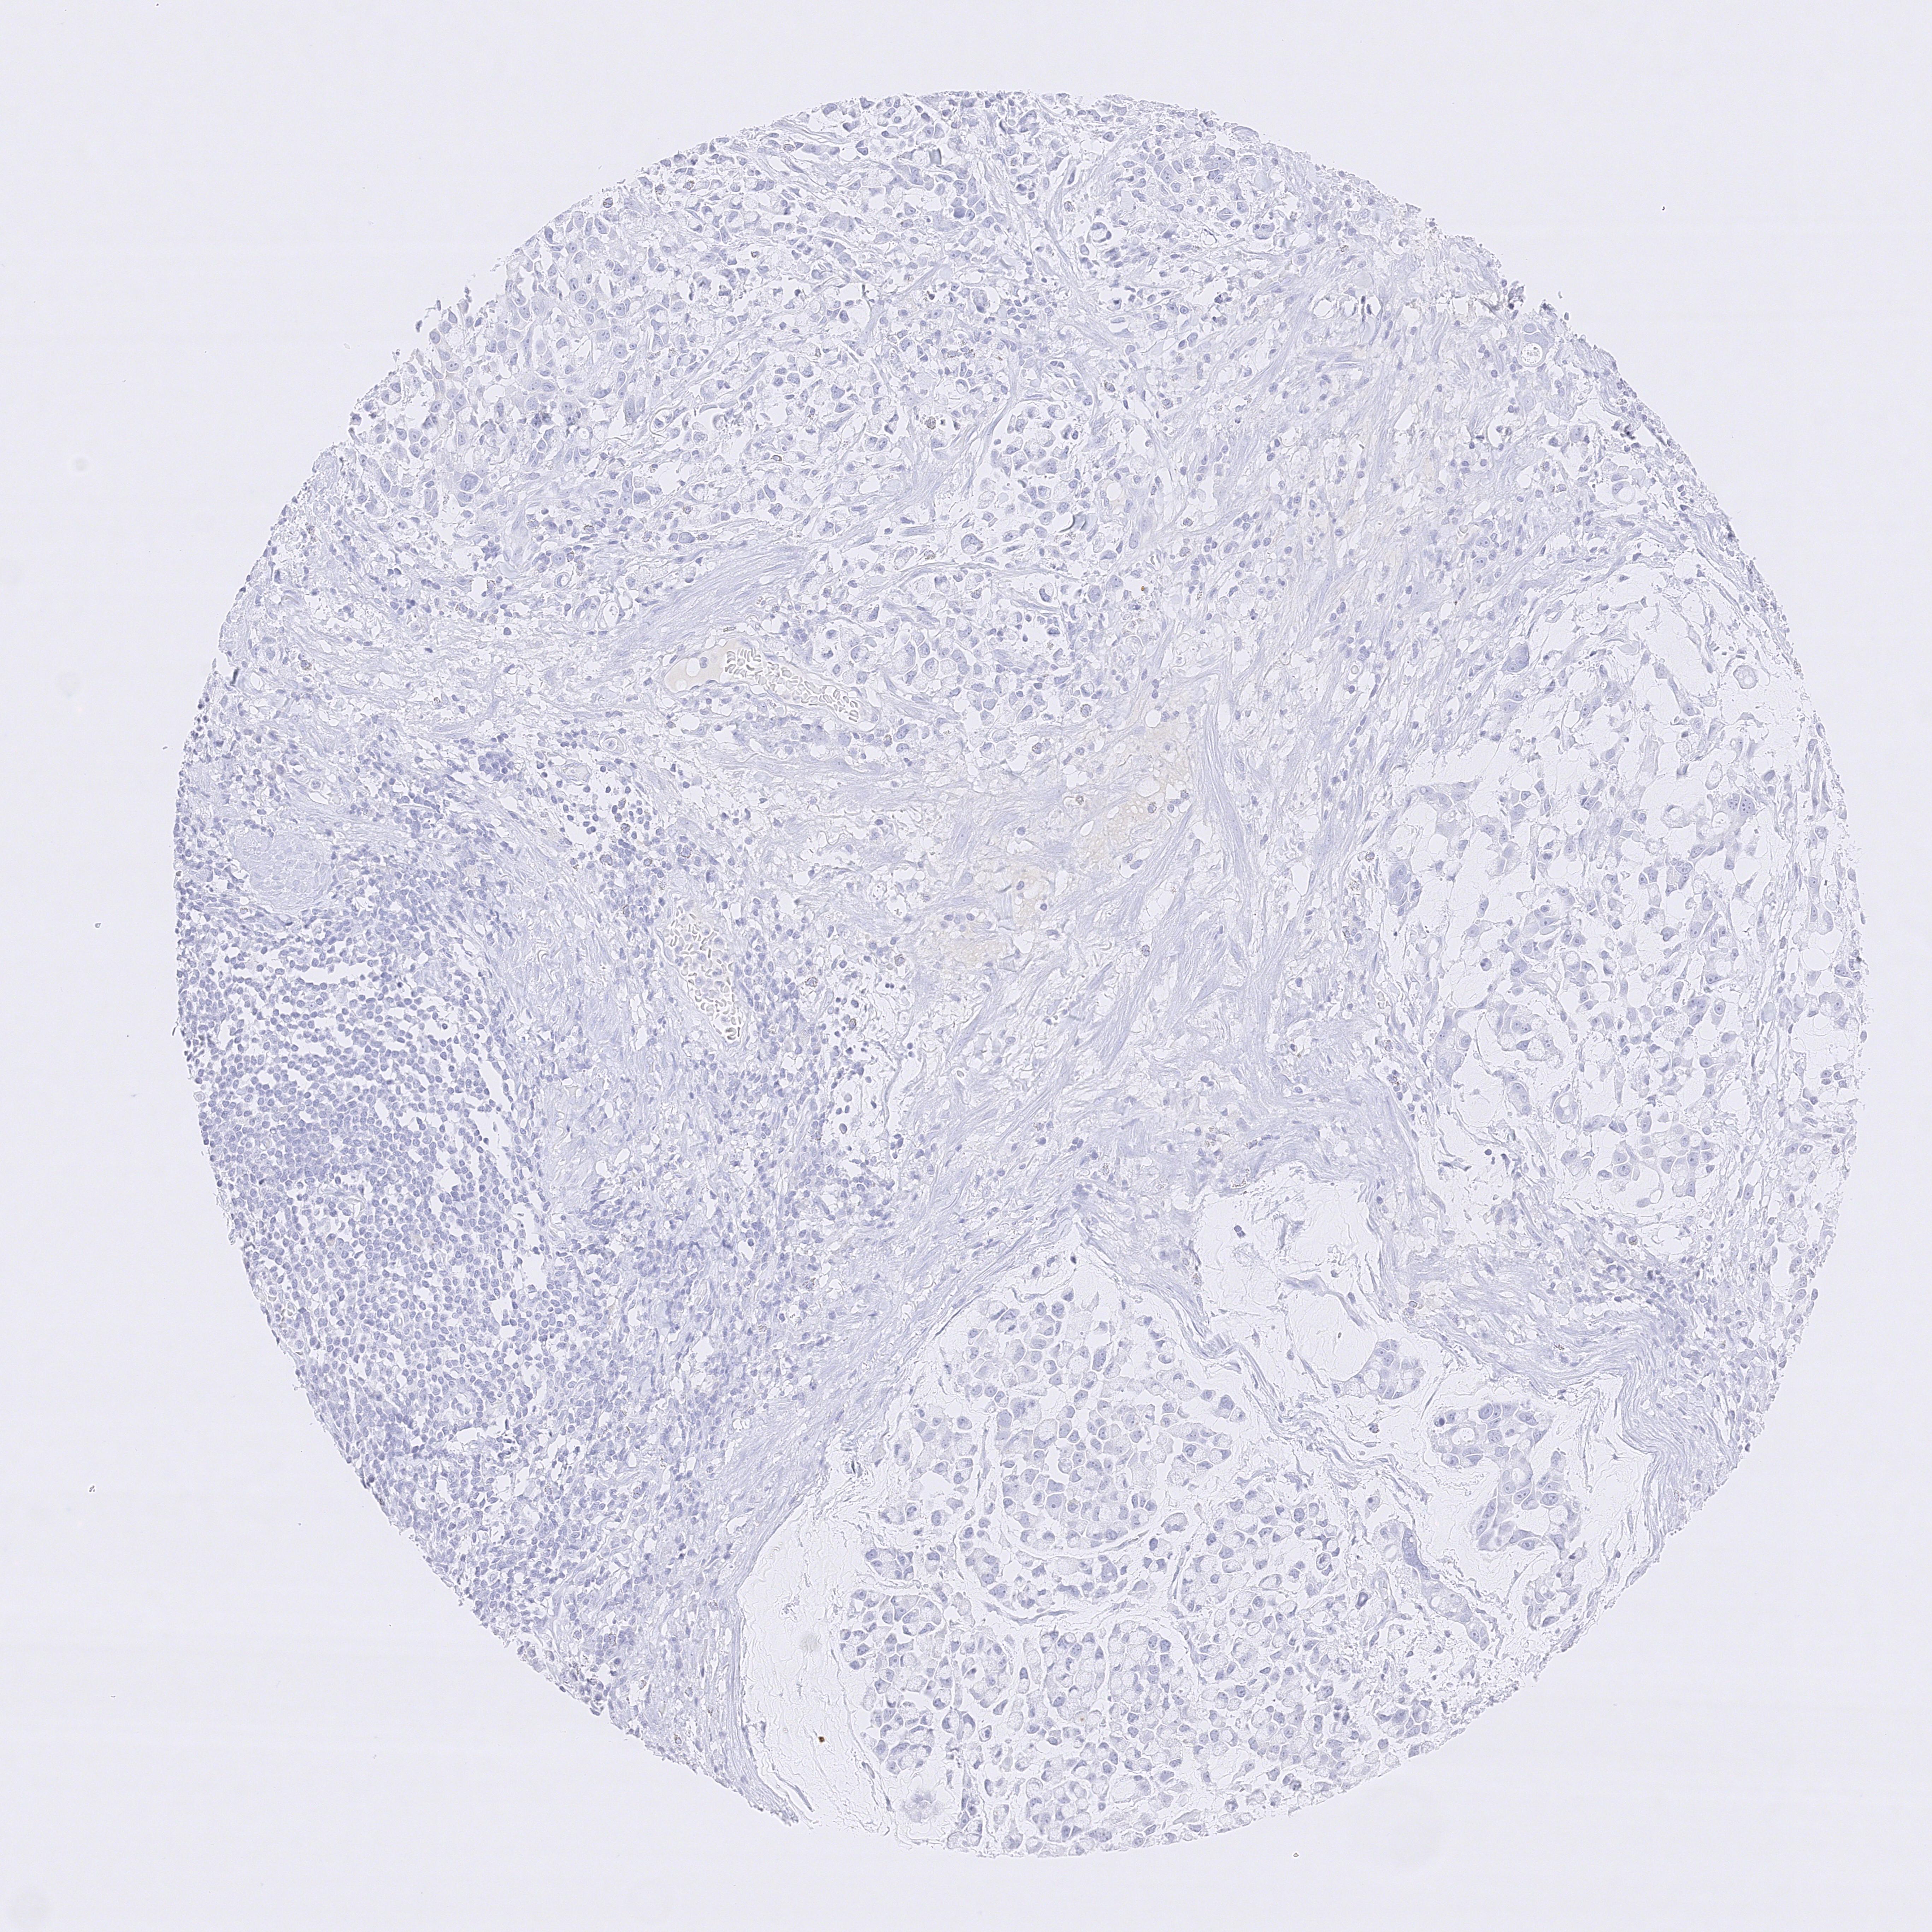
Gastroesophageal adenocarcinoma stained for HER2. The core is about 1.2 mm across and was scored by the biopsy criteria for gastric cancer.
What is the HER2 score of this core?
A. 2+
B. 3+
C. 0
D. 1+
C. 0